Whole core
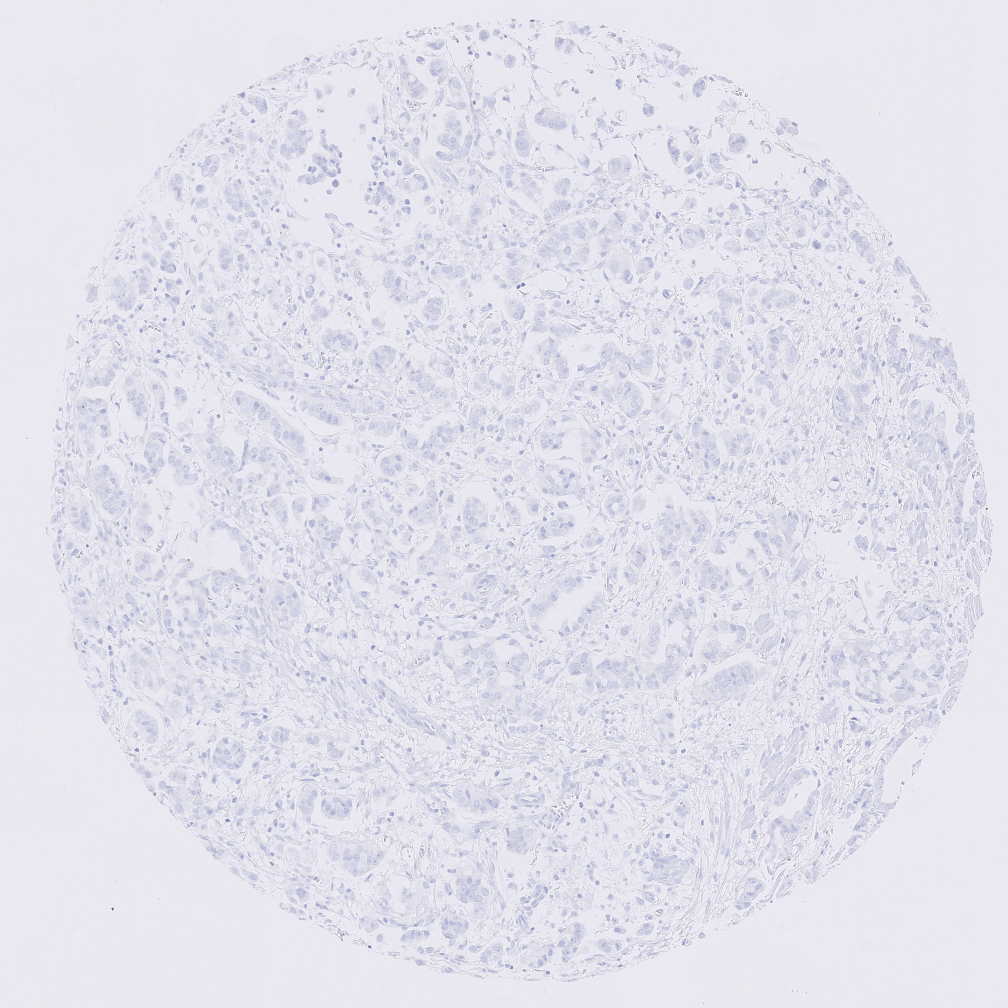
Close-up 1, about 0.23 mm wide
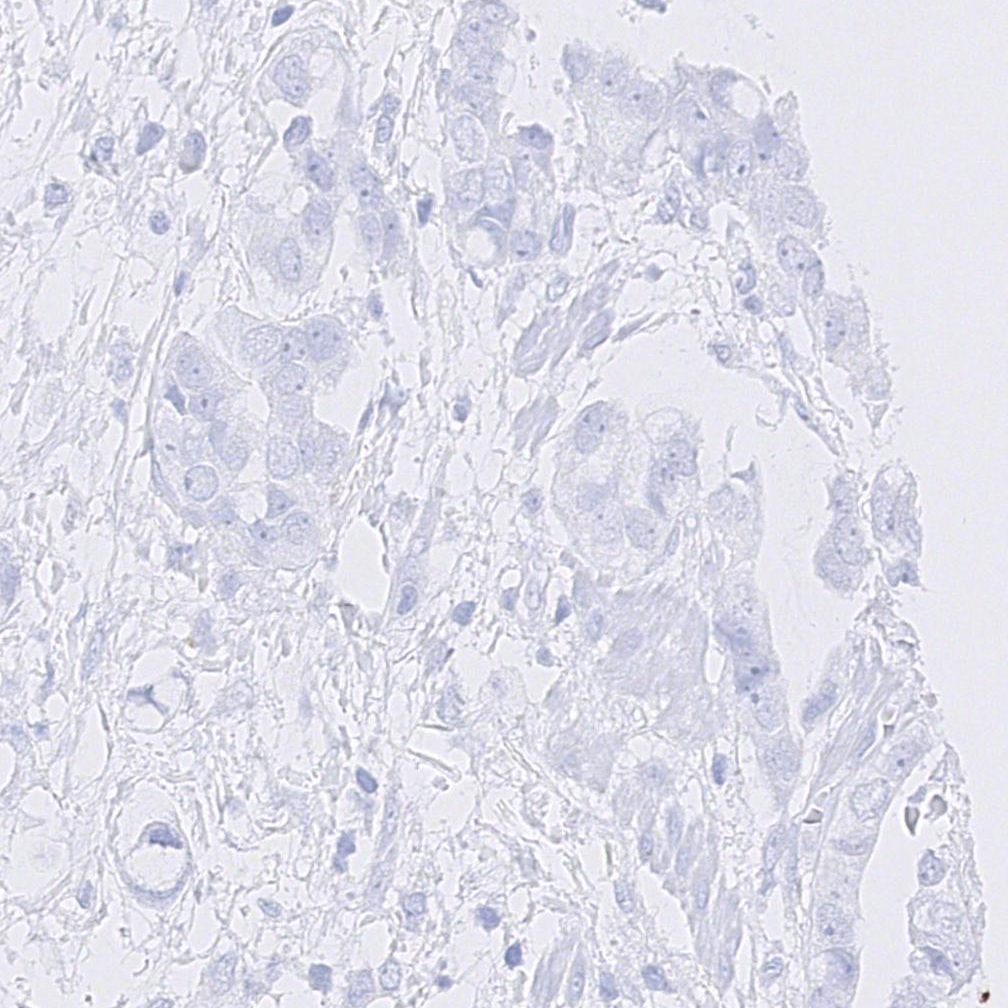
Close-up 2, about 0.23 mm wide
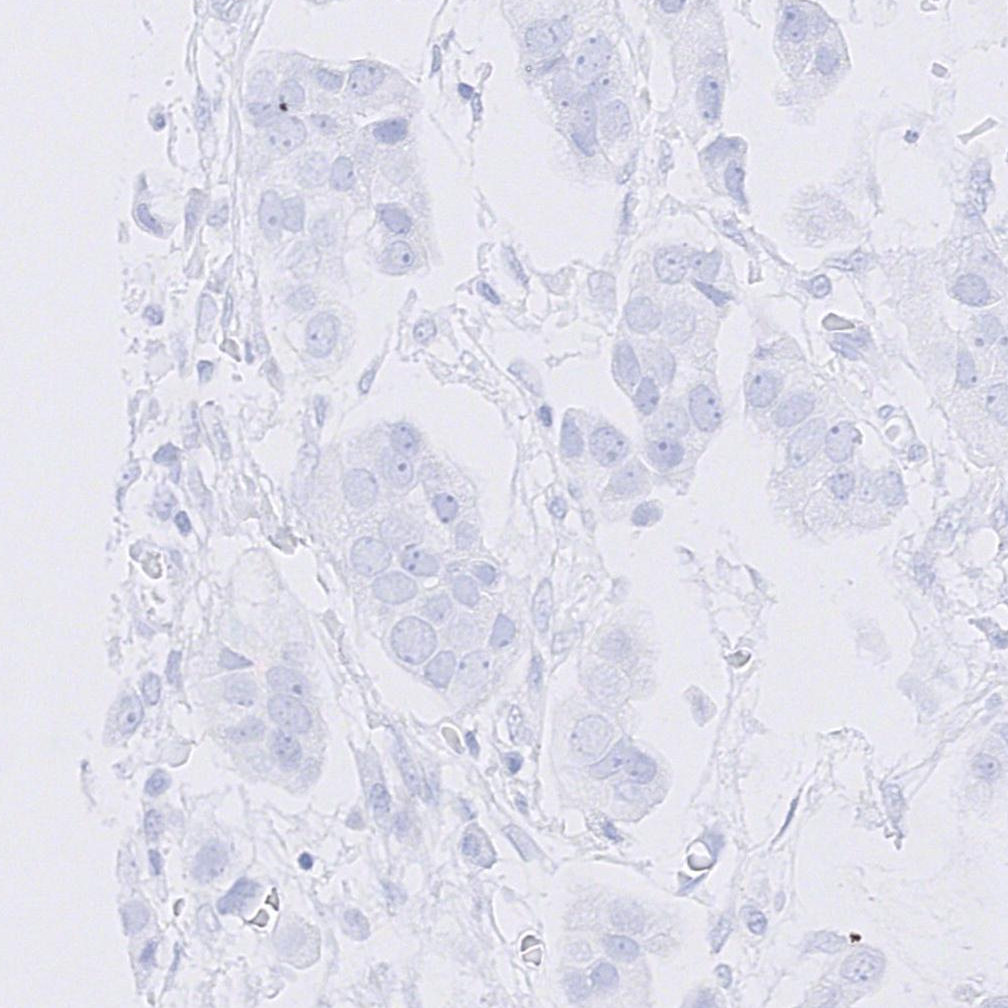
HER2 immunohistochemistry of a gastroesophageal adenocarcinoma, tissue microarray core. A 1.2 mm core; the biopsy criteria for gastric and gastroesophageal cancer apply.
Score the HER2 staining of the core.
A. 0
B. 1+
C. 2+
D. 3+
A. 0